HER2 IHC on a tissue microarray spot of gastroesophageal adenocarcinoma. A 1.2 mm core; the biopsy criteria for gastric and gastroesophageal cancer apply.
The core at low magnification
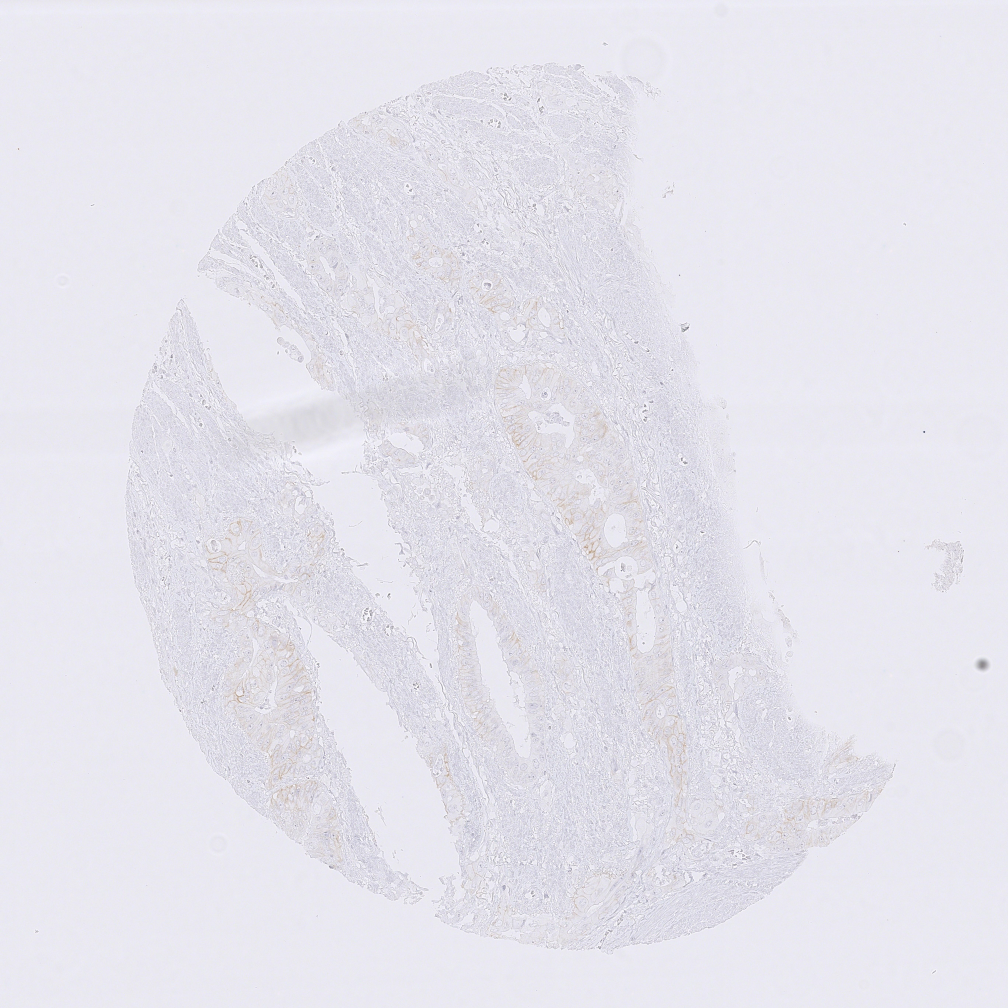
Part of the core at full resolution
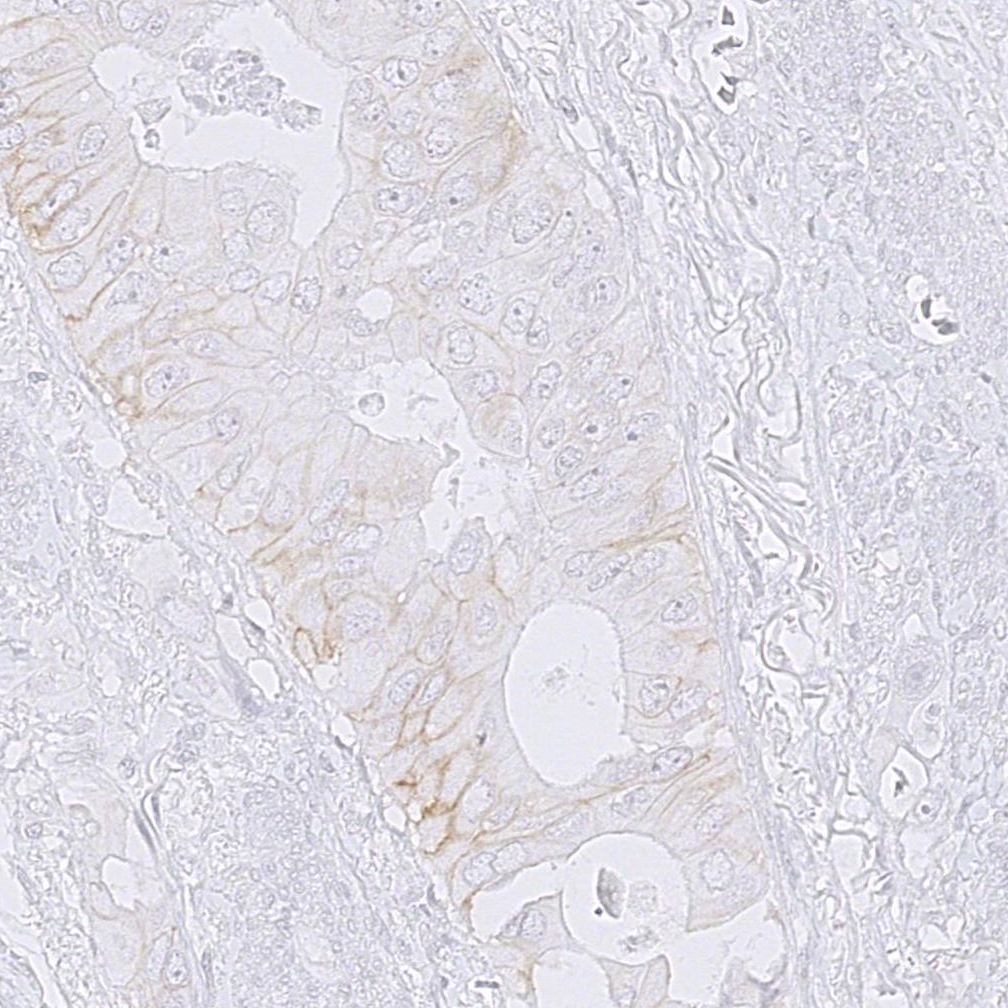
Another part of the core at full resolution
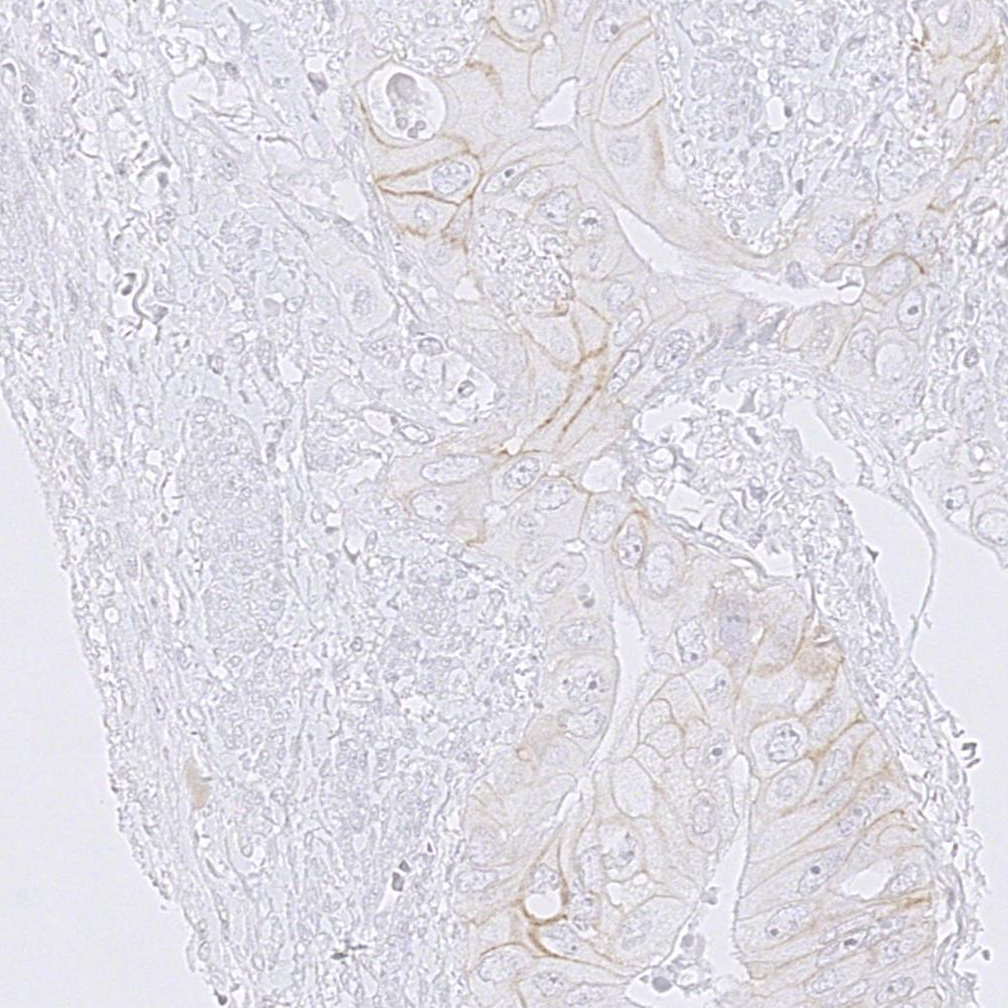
Negative for HER2 by immunohistochemistry (score 0).